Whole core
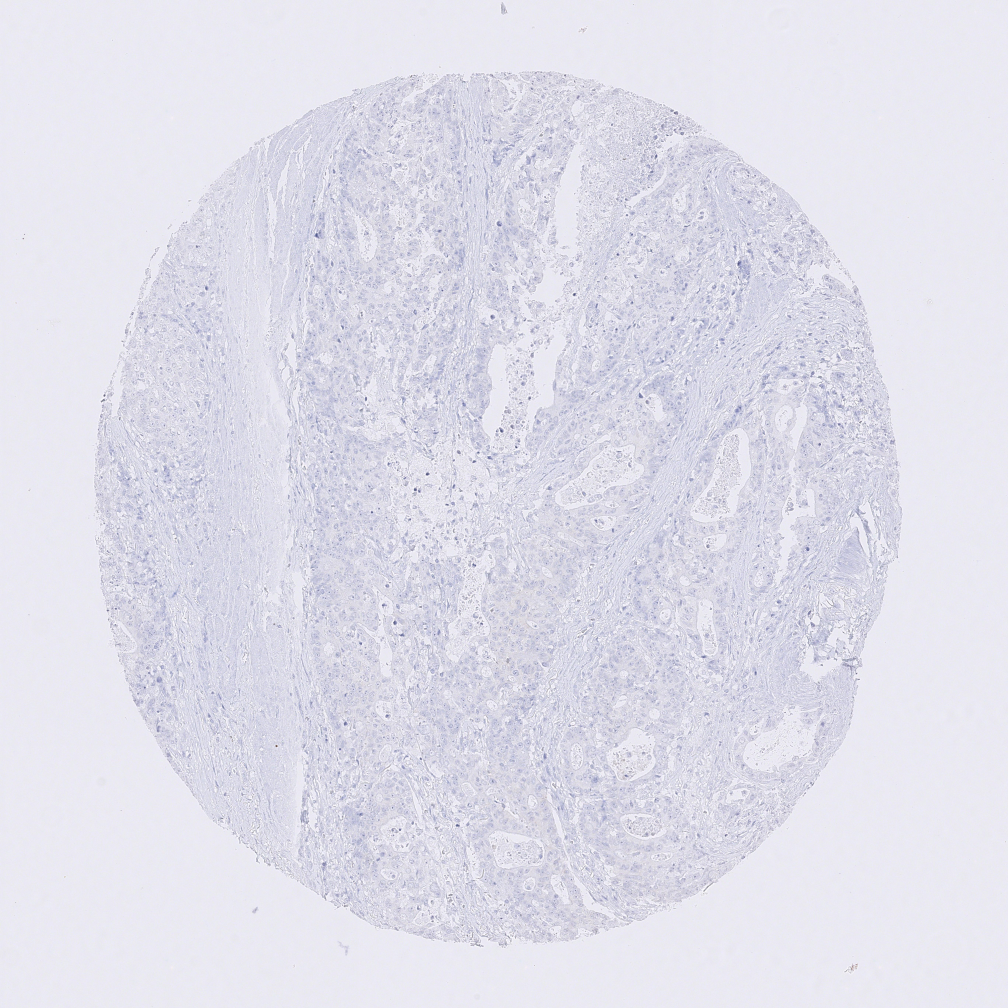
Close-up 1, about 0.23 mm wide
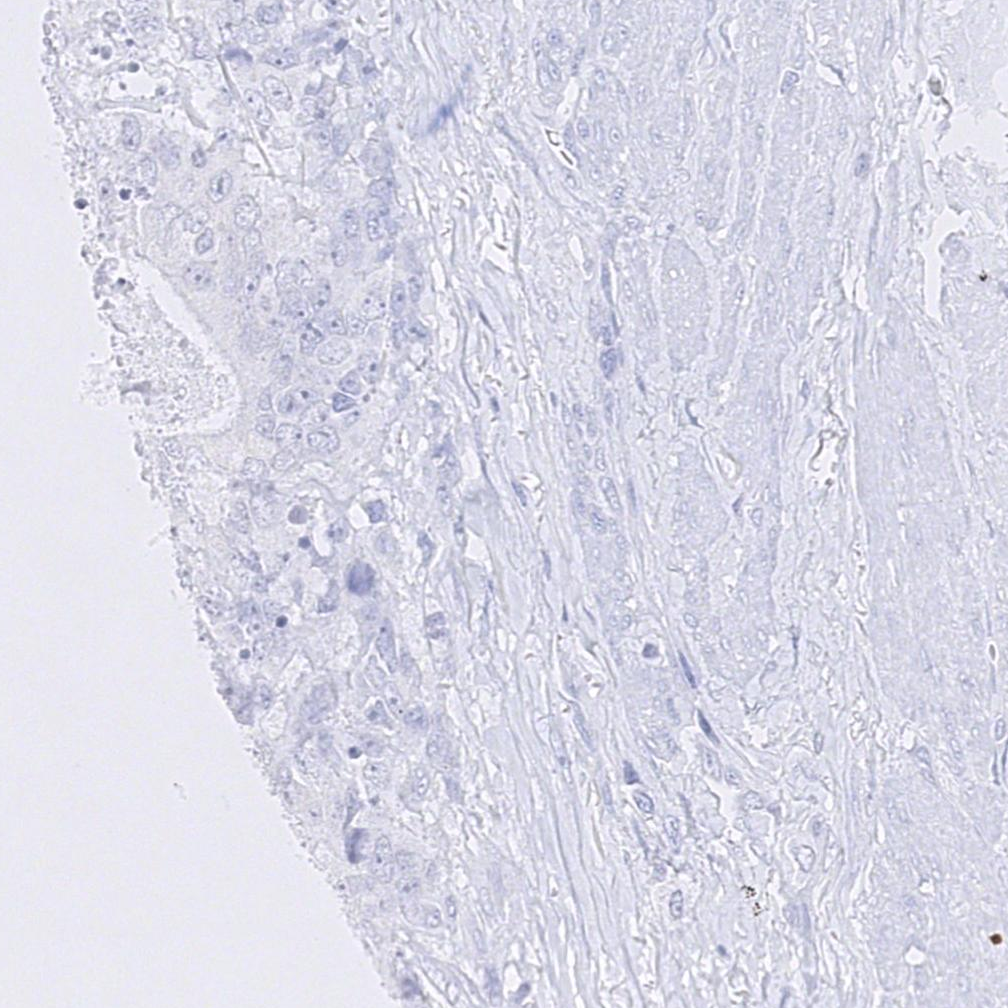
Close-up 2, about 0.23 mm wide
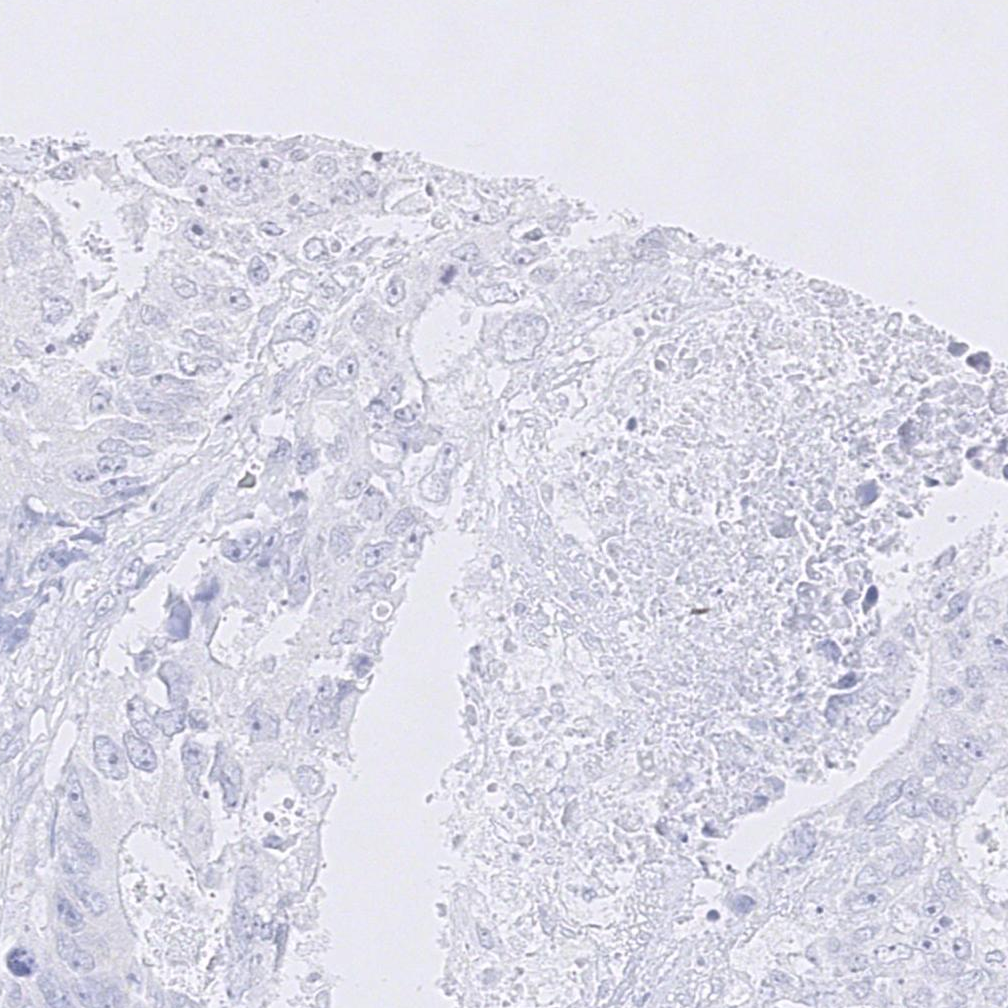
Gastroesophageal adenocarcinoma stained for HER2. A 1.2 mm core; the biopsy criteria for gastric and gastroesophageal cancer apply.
HER2 score: 0
Interpretation: negative